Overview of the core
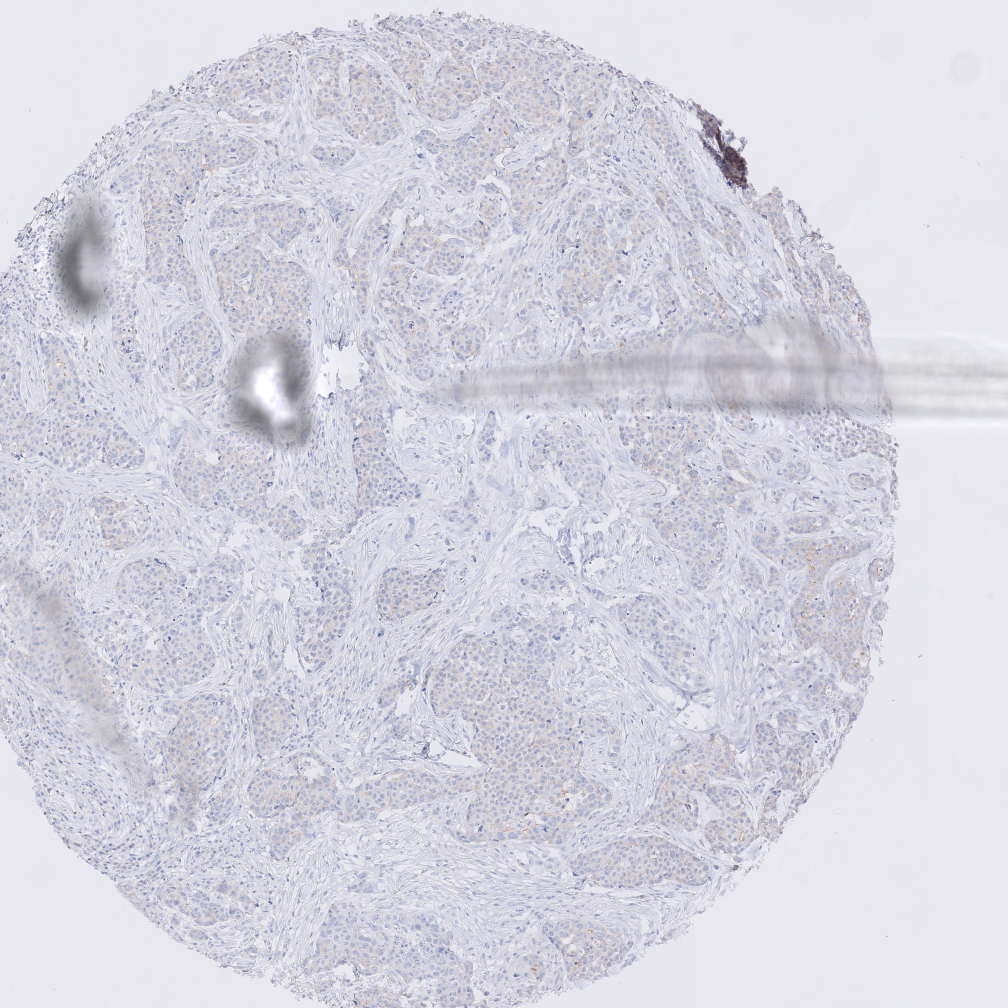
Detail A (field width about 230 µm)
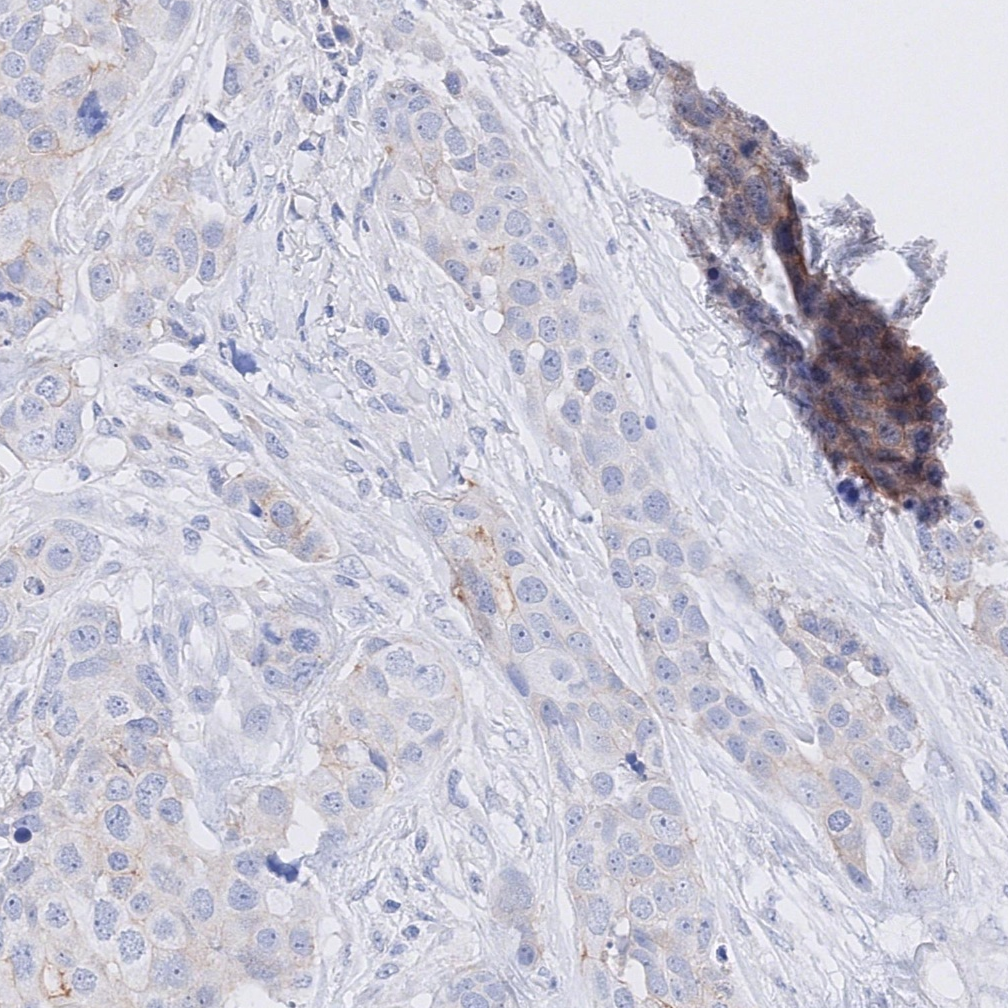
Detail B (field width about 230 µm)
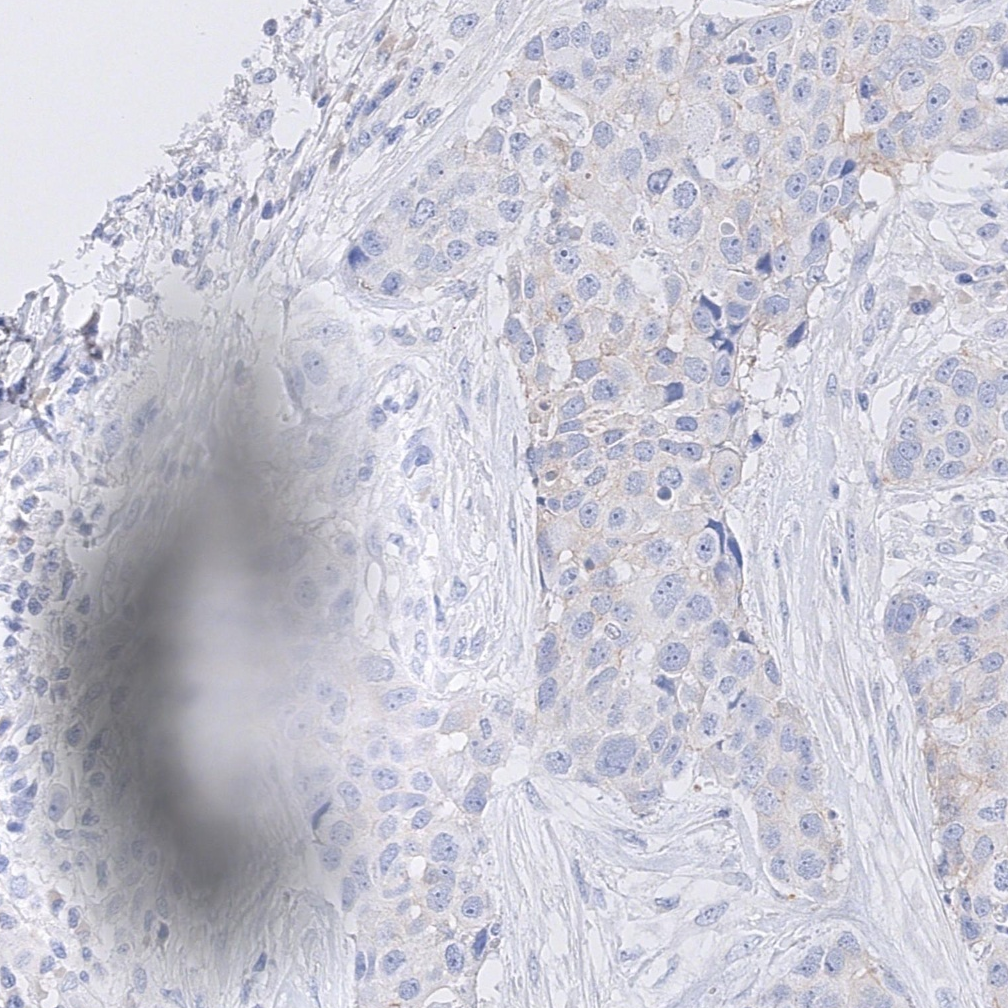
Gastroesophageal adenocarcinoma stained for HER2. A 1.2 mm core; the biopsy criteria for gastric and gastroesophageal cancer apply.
HER2 status: negative